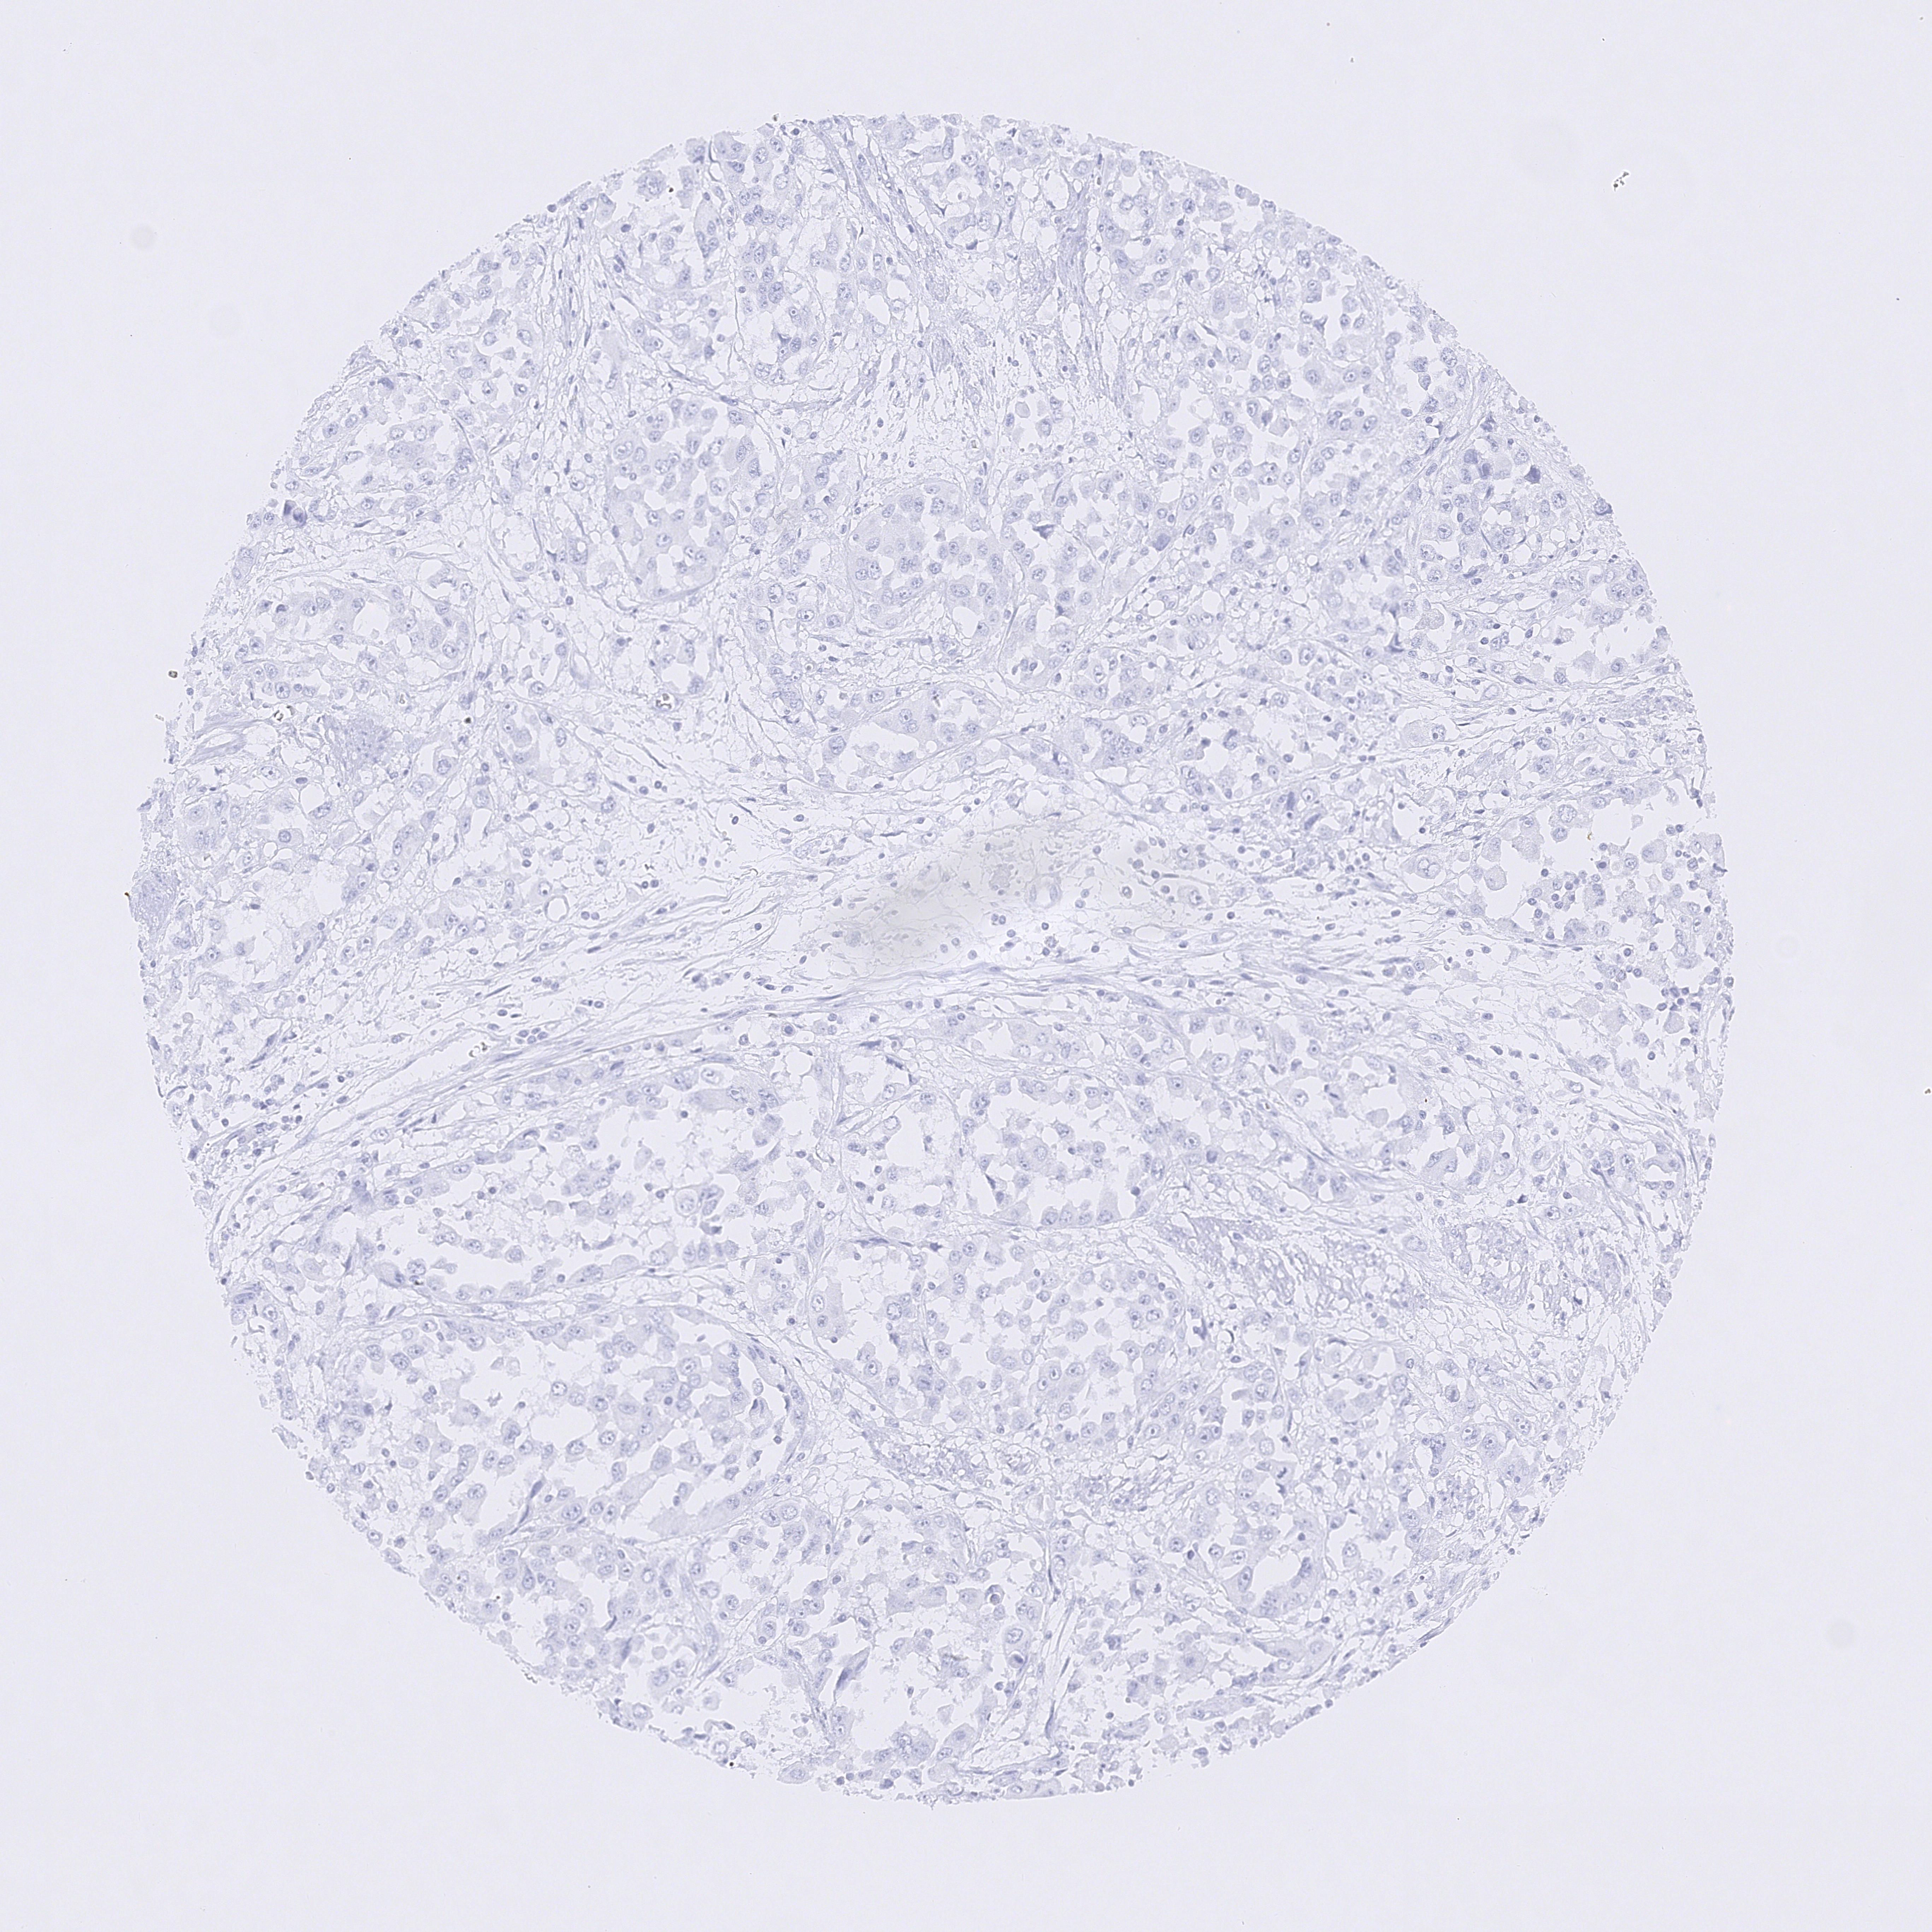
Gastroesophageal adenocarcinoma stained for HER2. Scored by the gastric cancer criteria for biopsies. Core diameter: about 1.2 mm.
IHC score: 0
Interpretation: negative